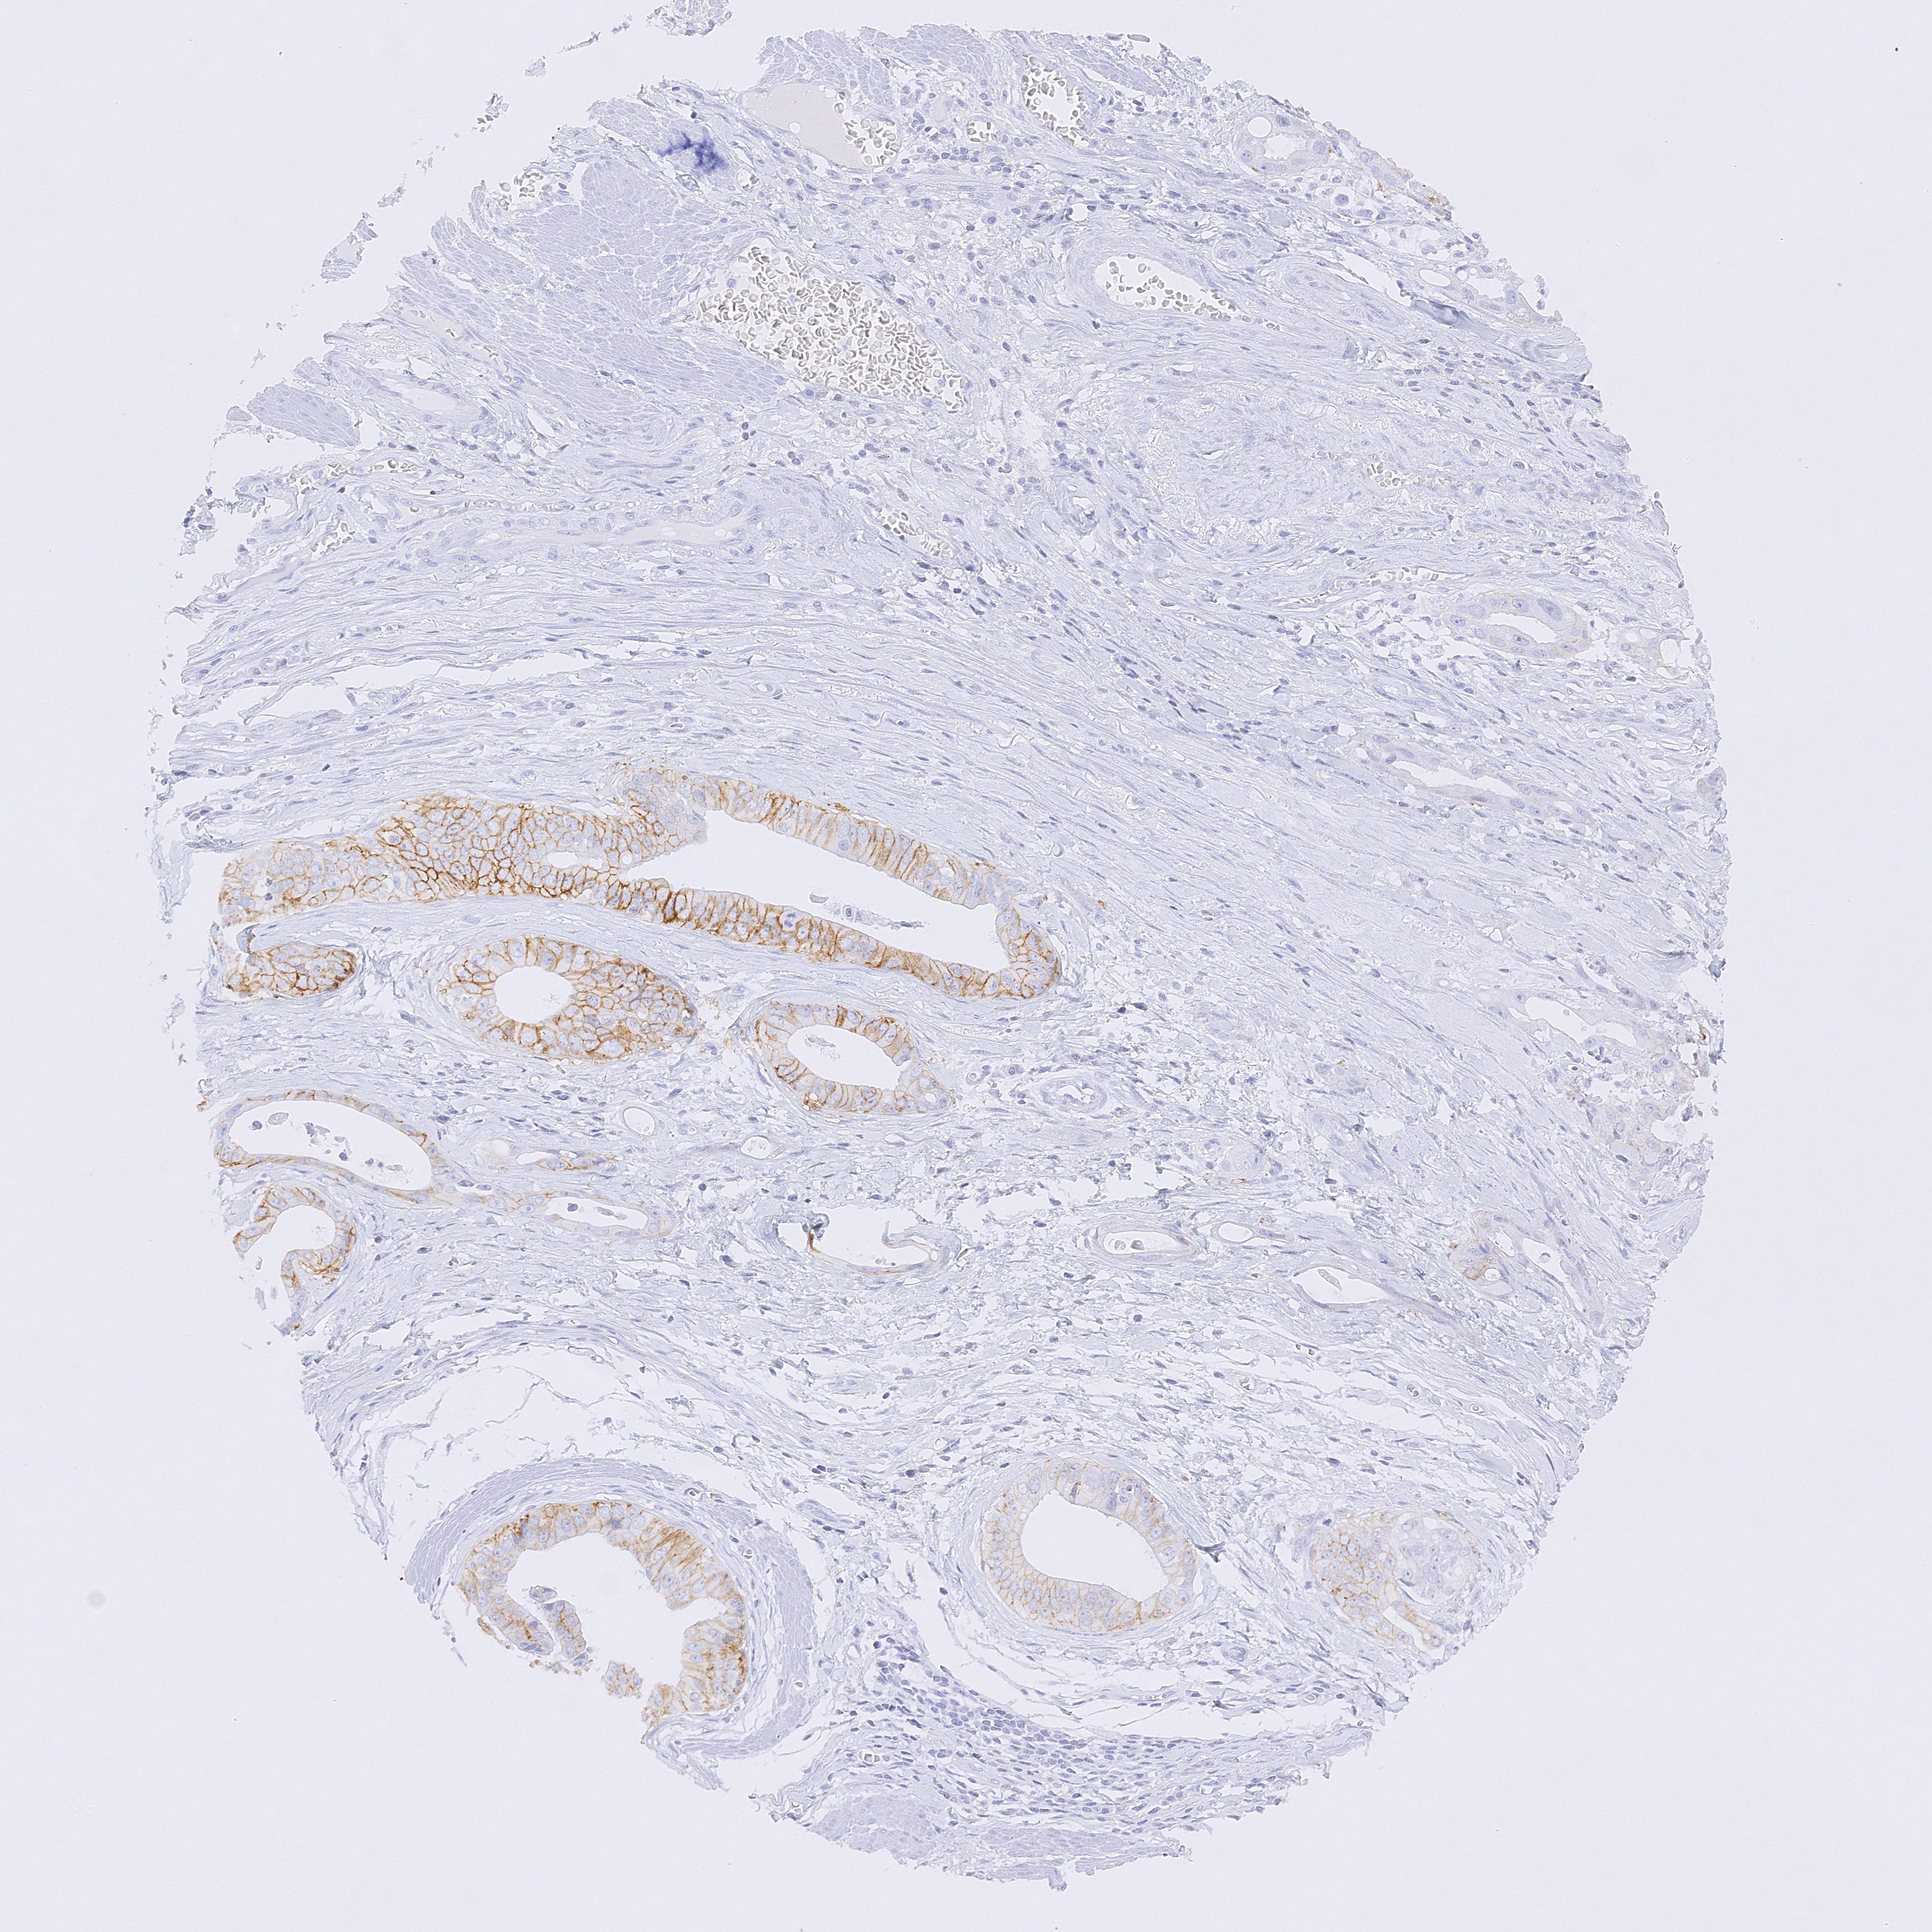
HER2 immunohistochemistry of a gastroesophageal adenocarcinoma, tissue microarray core.
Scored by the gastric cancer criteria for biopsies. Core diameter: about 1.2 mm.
HER2 IHC score: 2+ (equivocal).
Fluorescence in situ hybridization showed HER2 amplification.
The final HER2 status is positive.